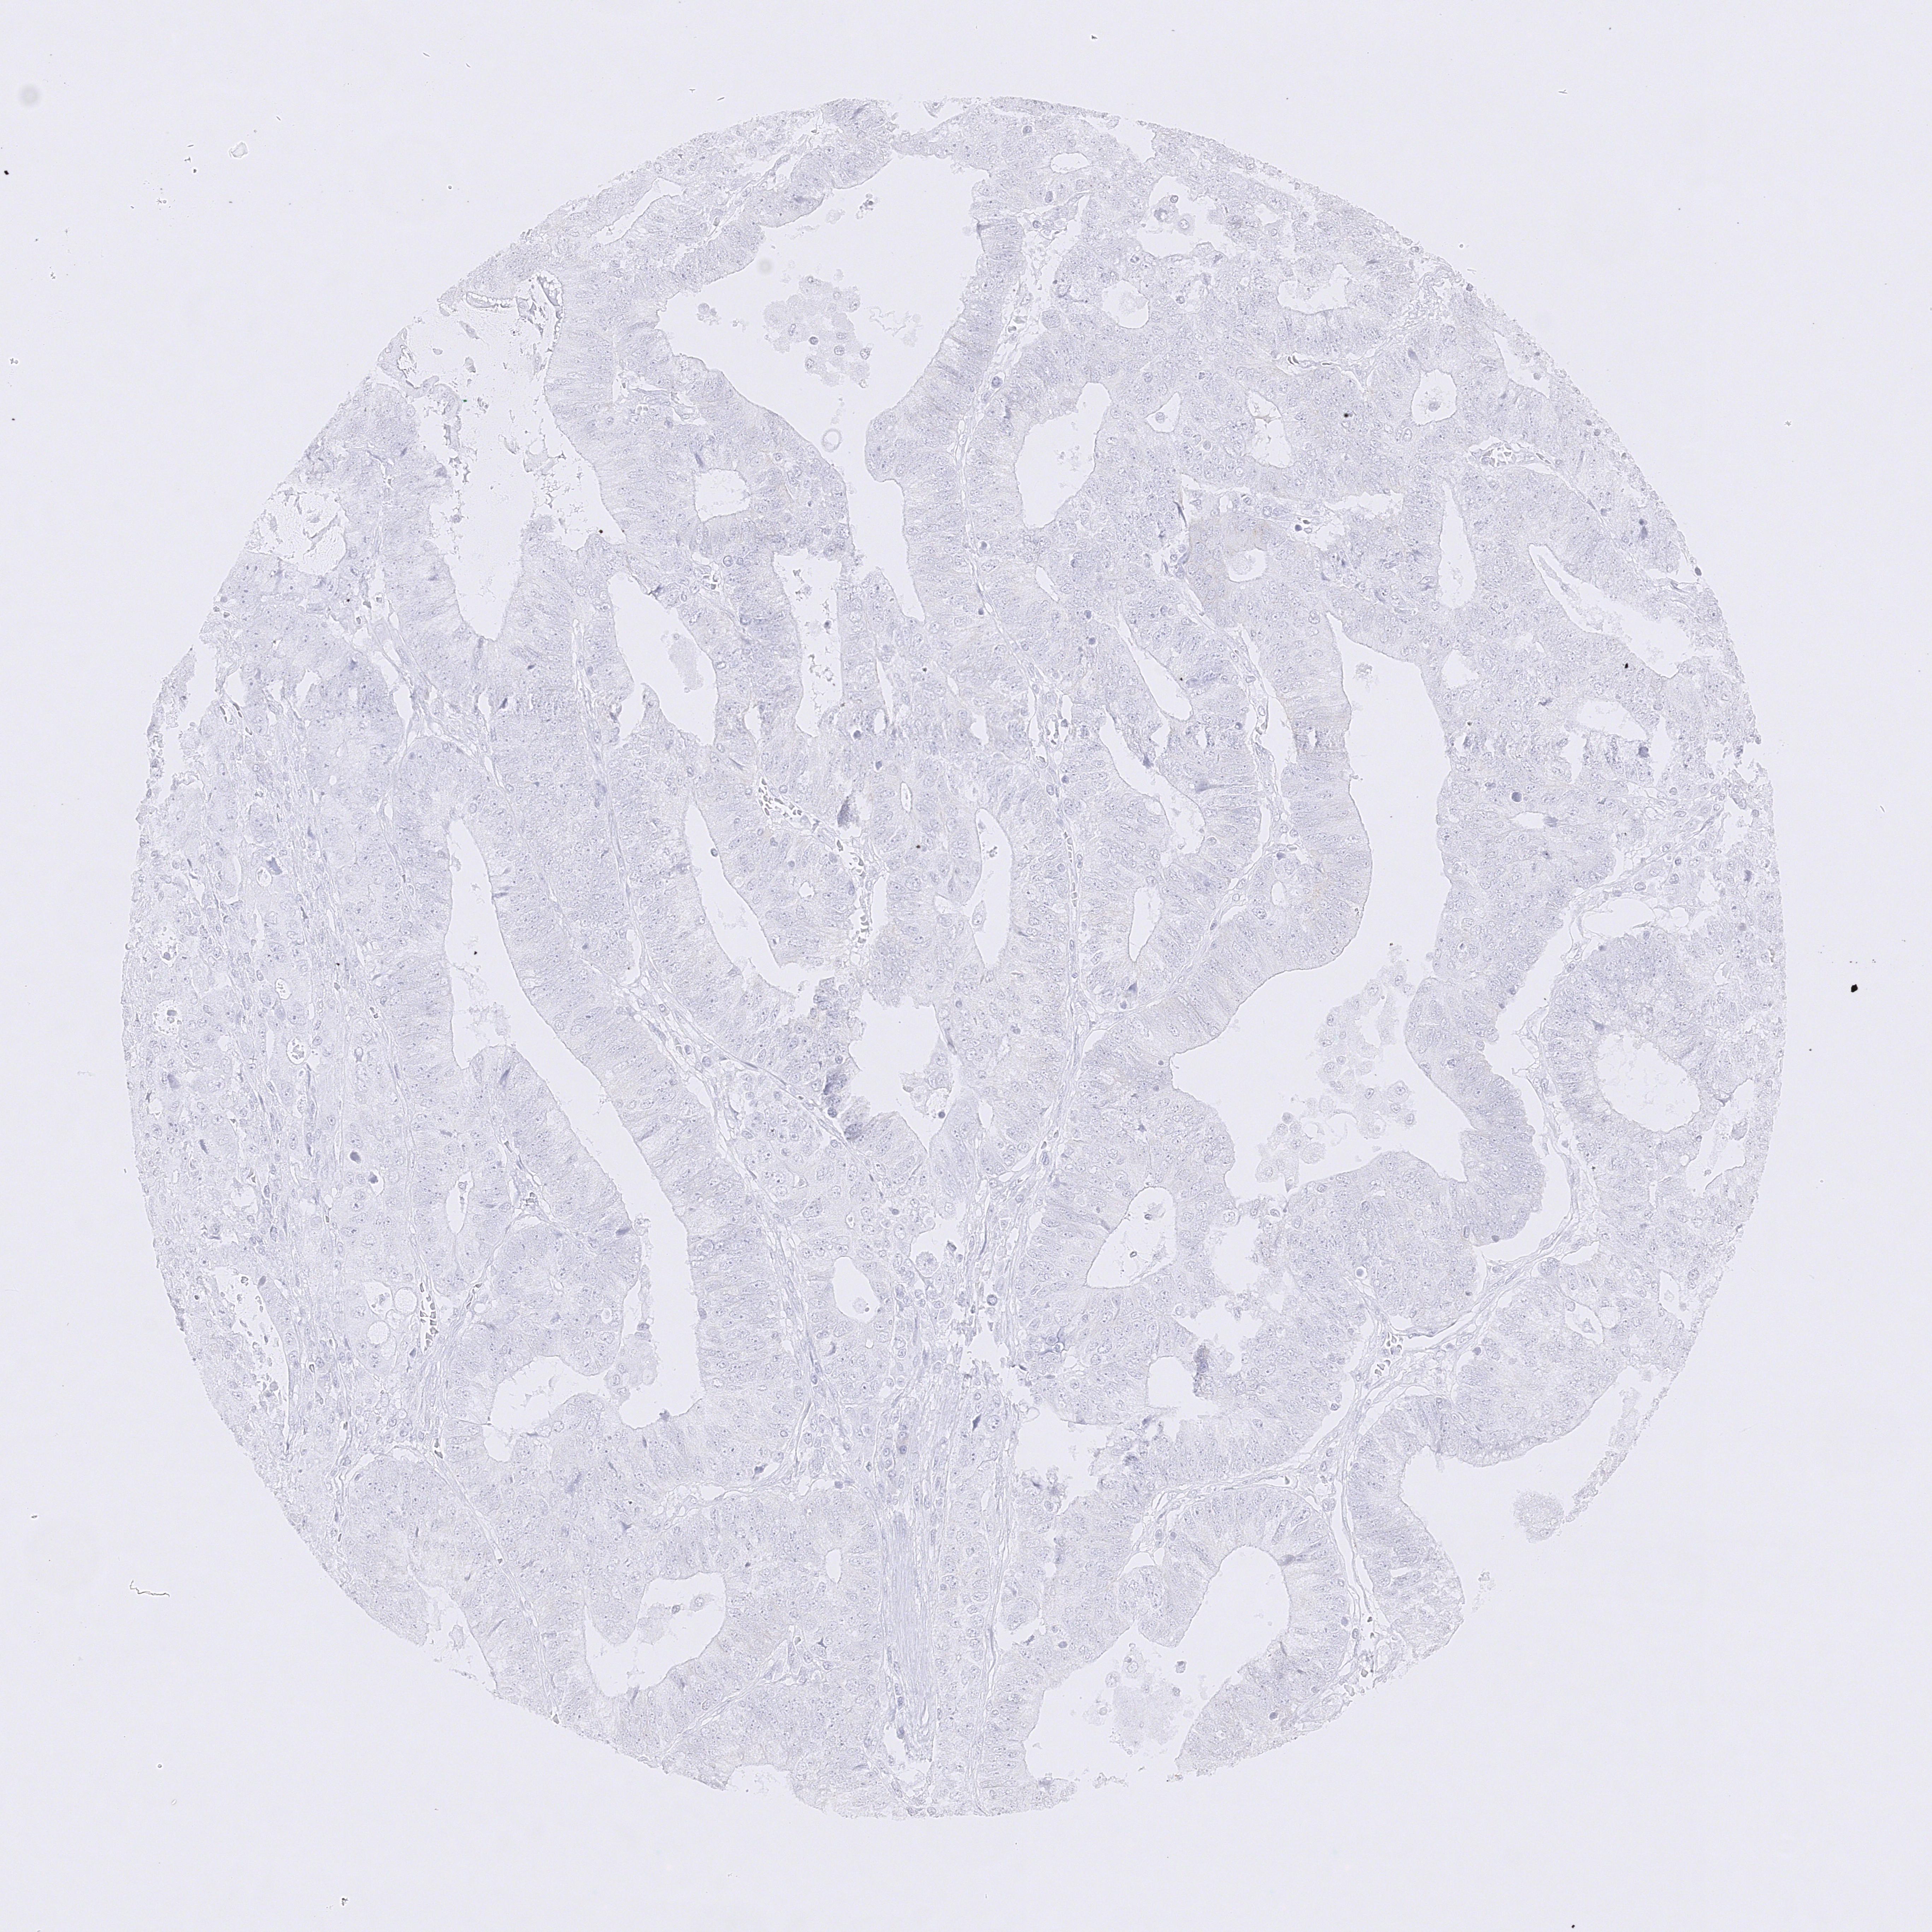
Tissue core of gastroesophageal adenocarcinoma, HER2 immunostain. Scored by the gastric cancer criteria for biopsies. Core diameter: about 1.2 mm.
HER2 IHC score: 0
Interpretation: negative